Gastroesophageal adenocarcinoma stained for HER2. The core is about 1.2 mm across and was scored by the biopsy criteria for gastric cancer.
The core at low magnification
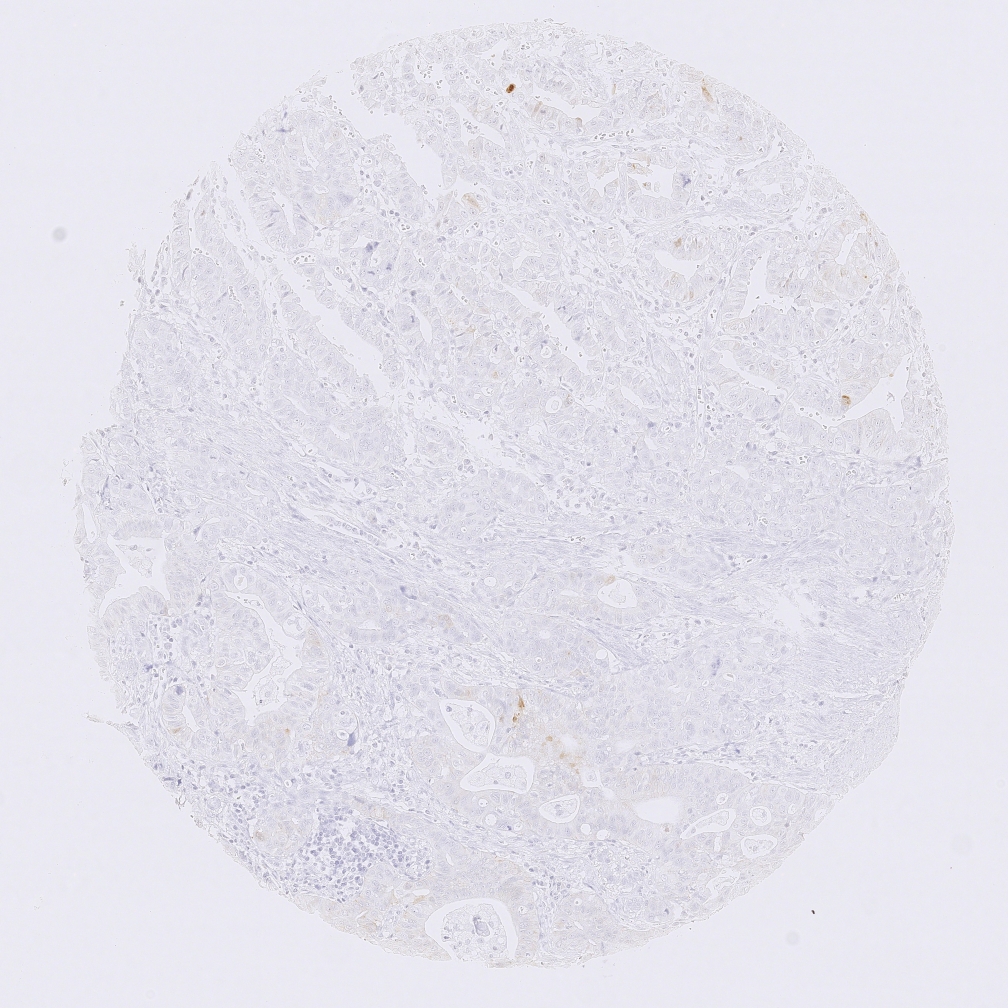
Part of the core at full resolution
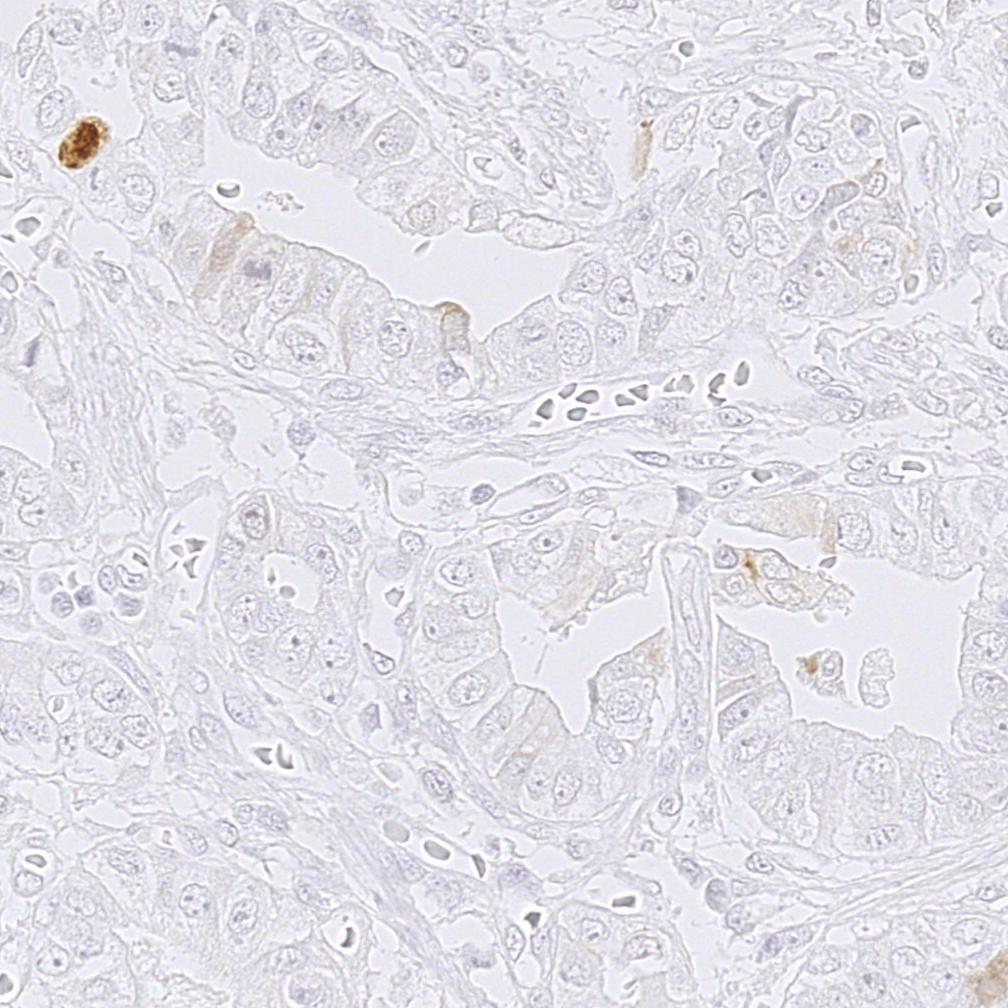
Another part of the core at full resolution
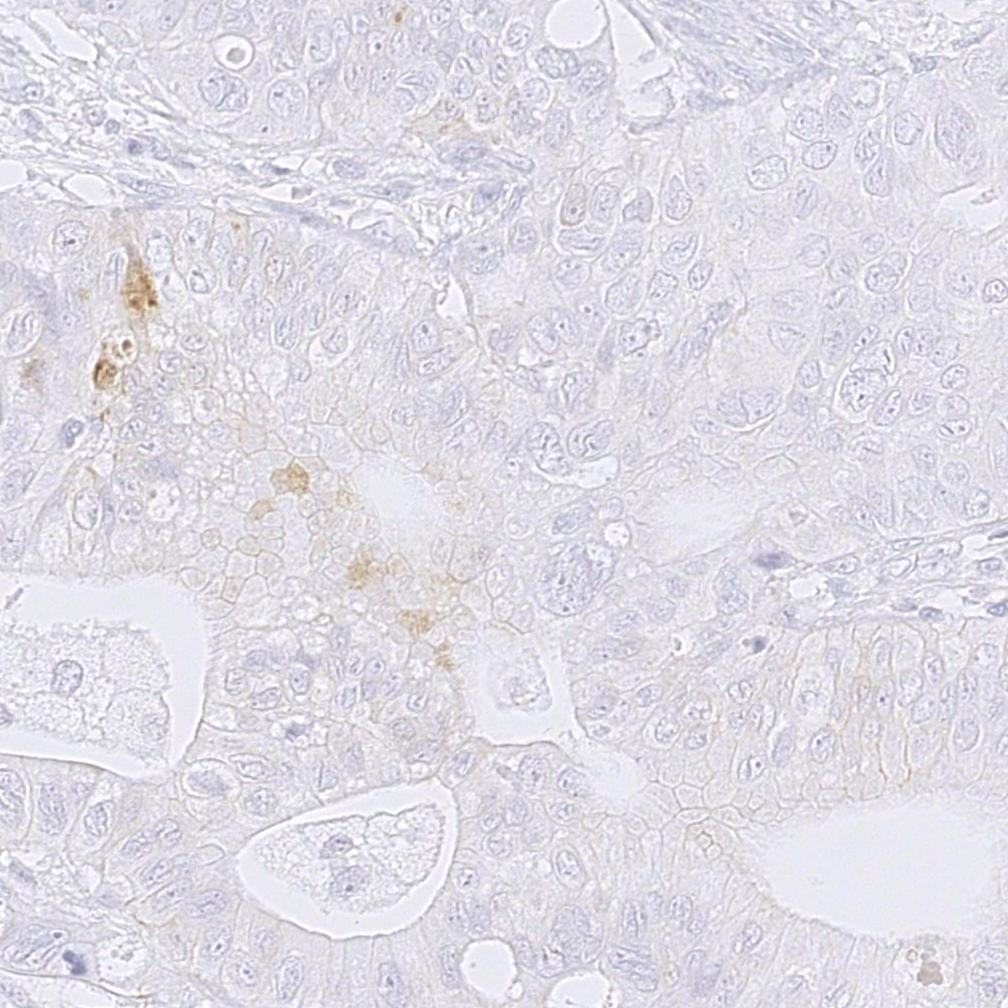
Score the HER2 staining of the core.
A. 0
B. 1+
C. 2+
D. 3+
A. 0